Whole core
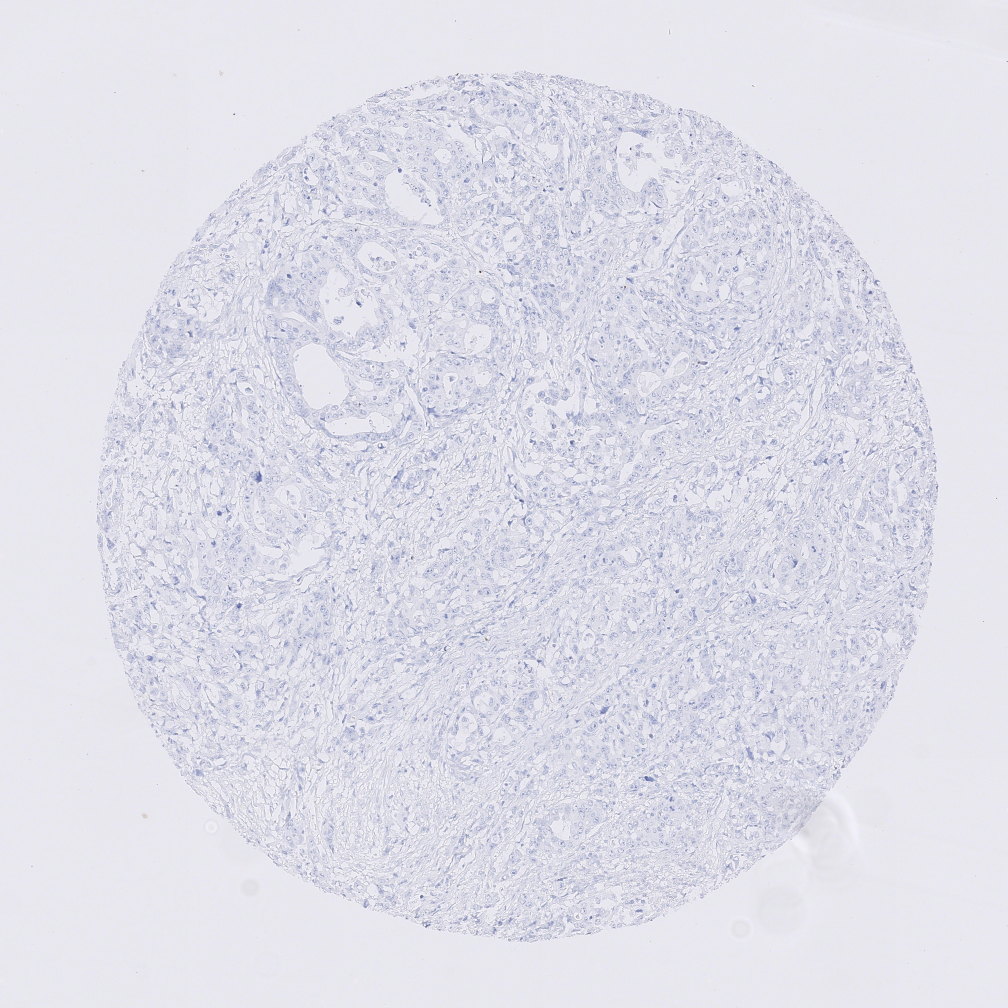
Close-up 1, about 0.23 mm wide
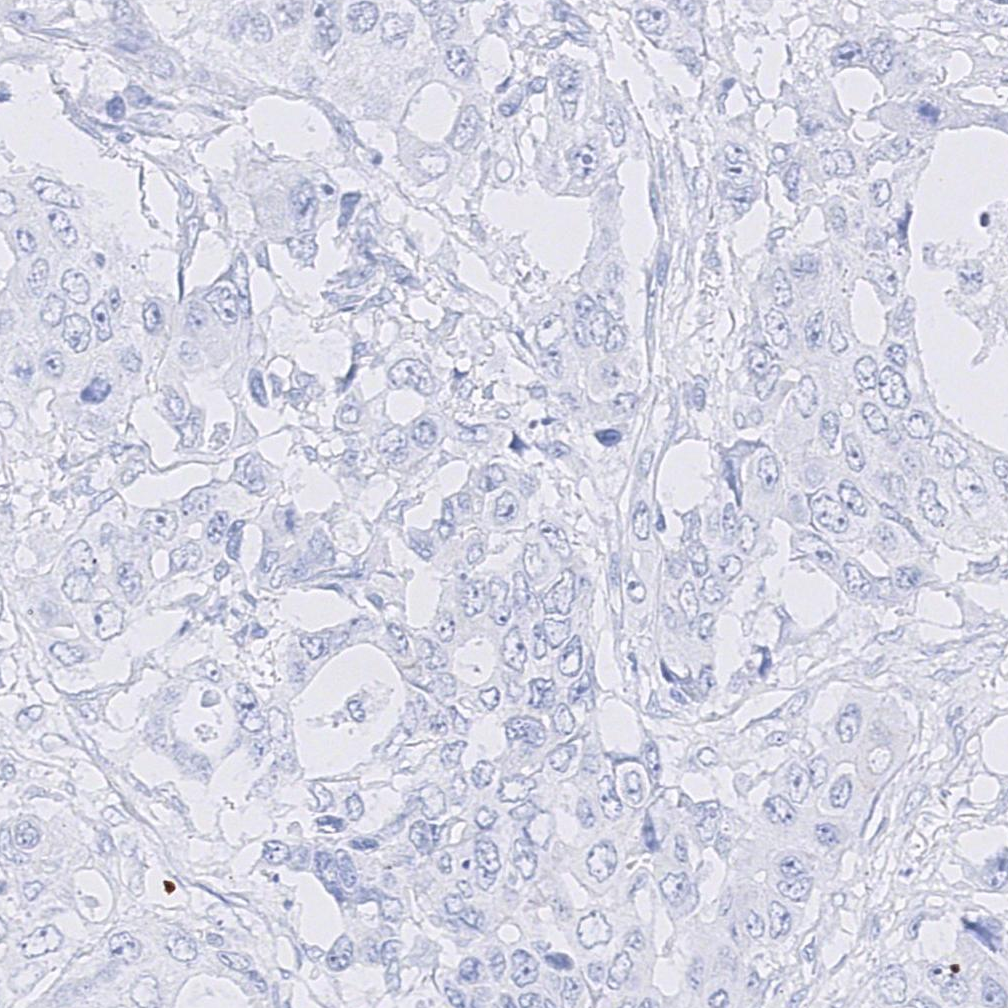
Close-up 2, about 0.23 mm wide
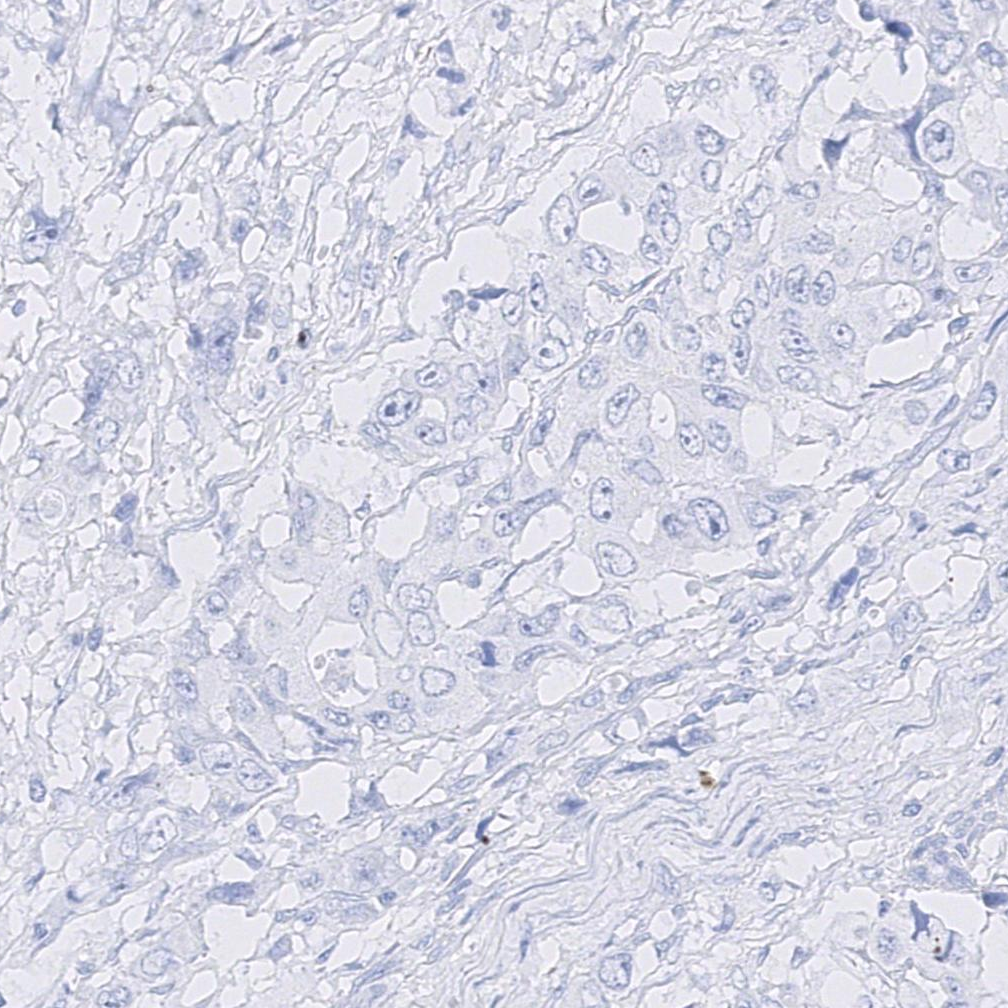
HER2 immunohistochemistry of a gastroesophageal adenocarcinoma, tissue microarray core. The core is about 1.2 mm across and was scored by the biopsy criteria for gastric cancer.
HER2 score: 0
Interpretation: negative